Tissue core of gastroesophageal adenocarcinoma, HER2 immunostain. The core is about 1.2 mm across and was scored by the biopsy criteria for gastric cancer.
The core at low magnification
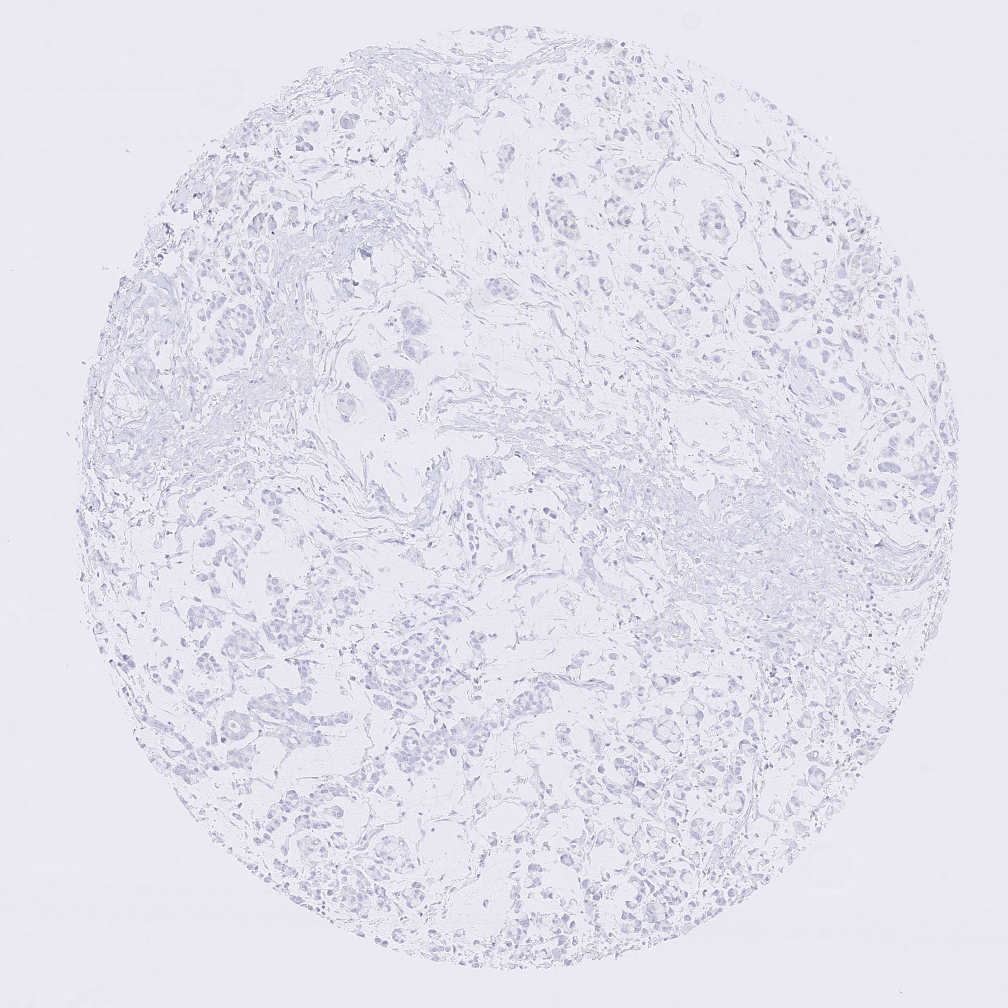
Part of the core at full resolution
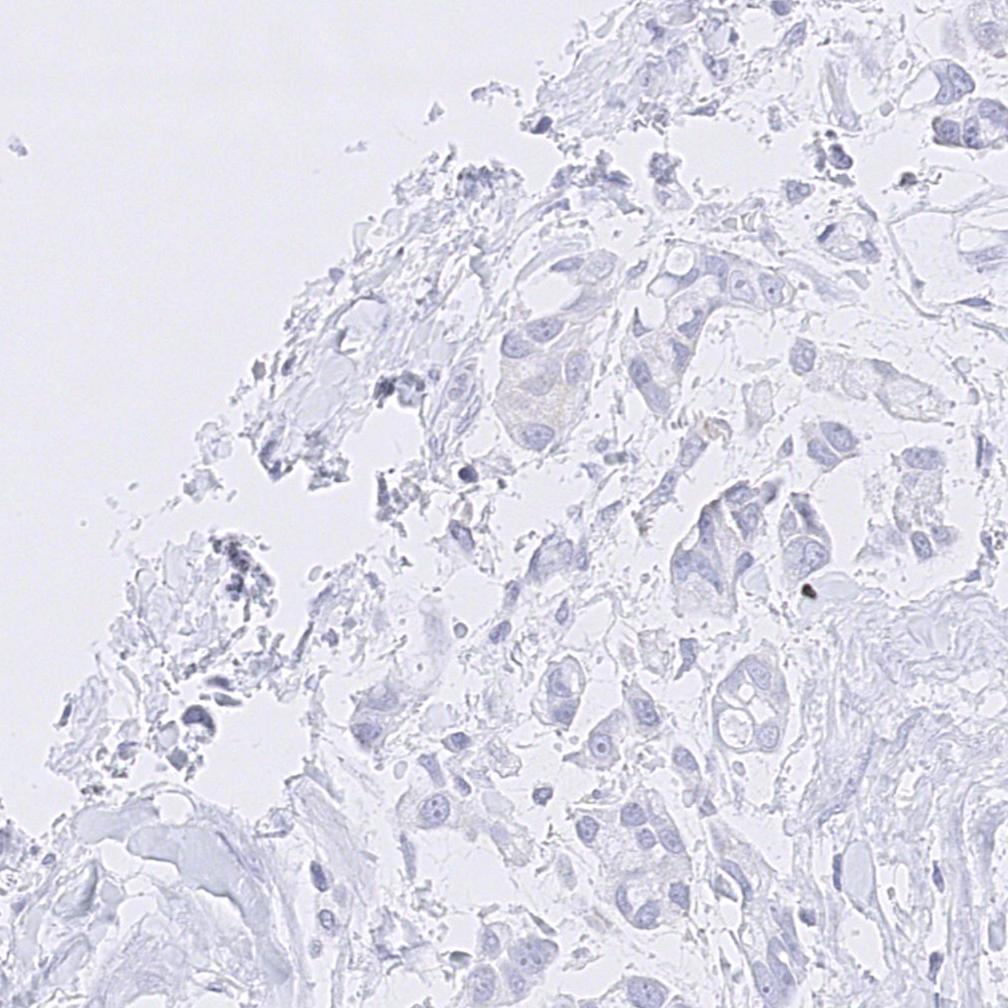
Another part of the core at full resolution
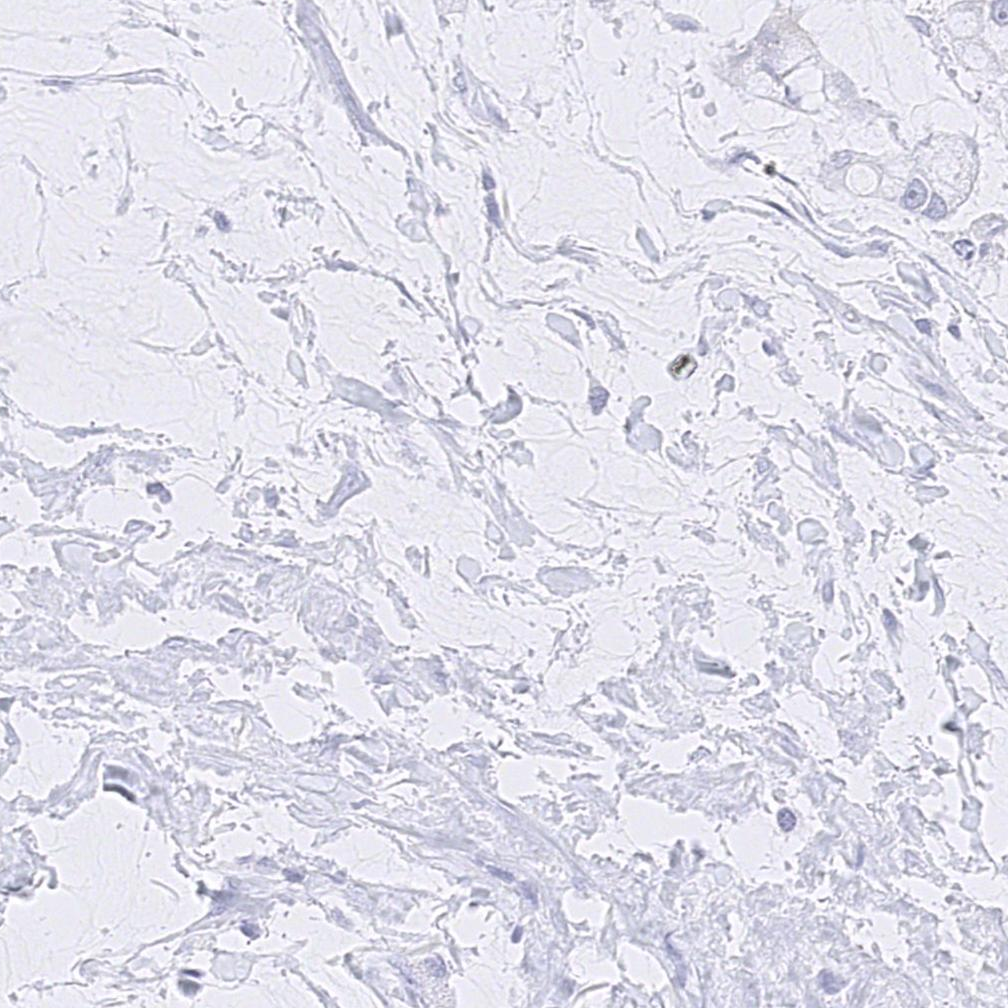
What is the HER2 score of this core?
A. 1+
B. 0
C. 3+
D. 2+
B. 0